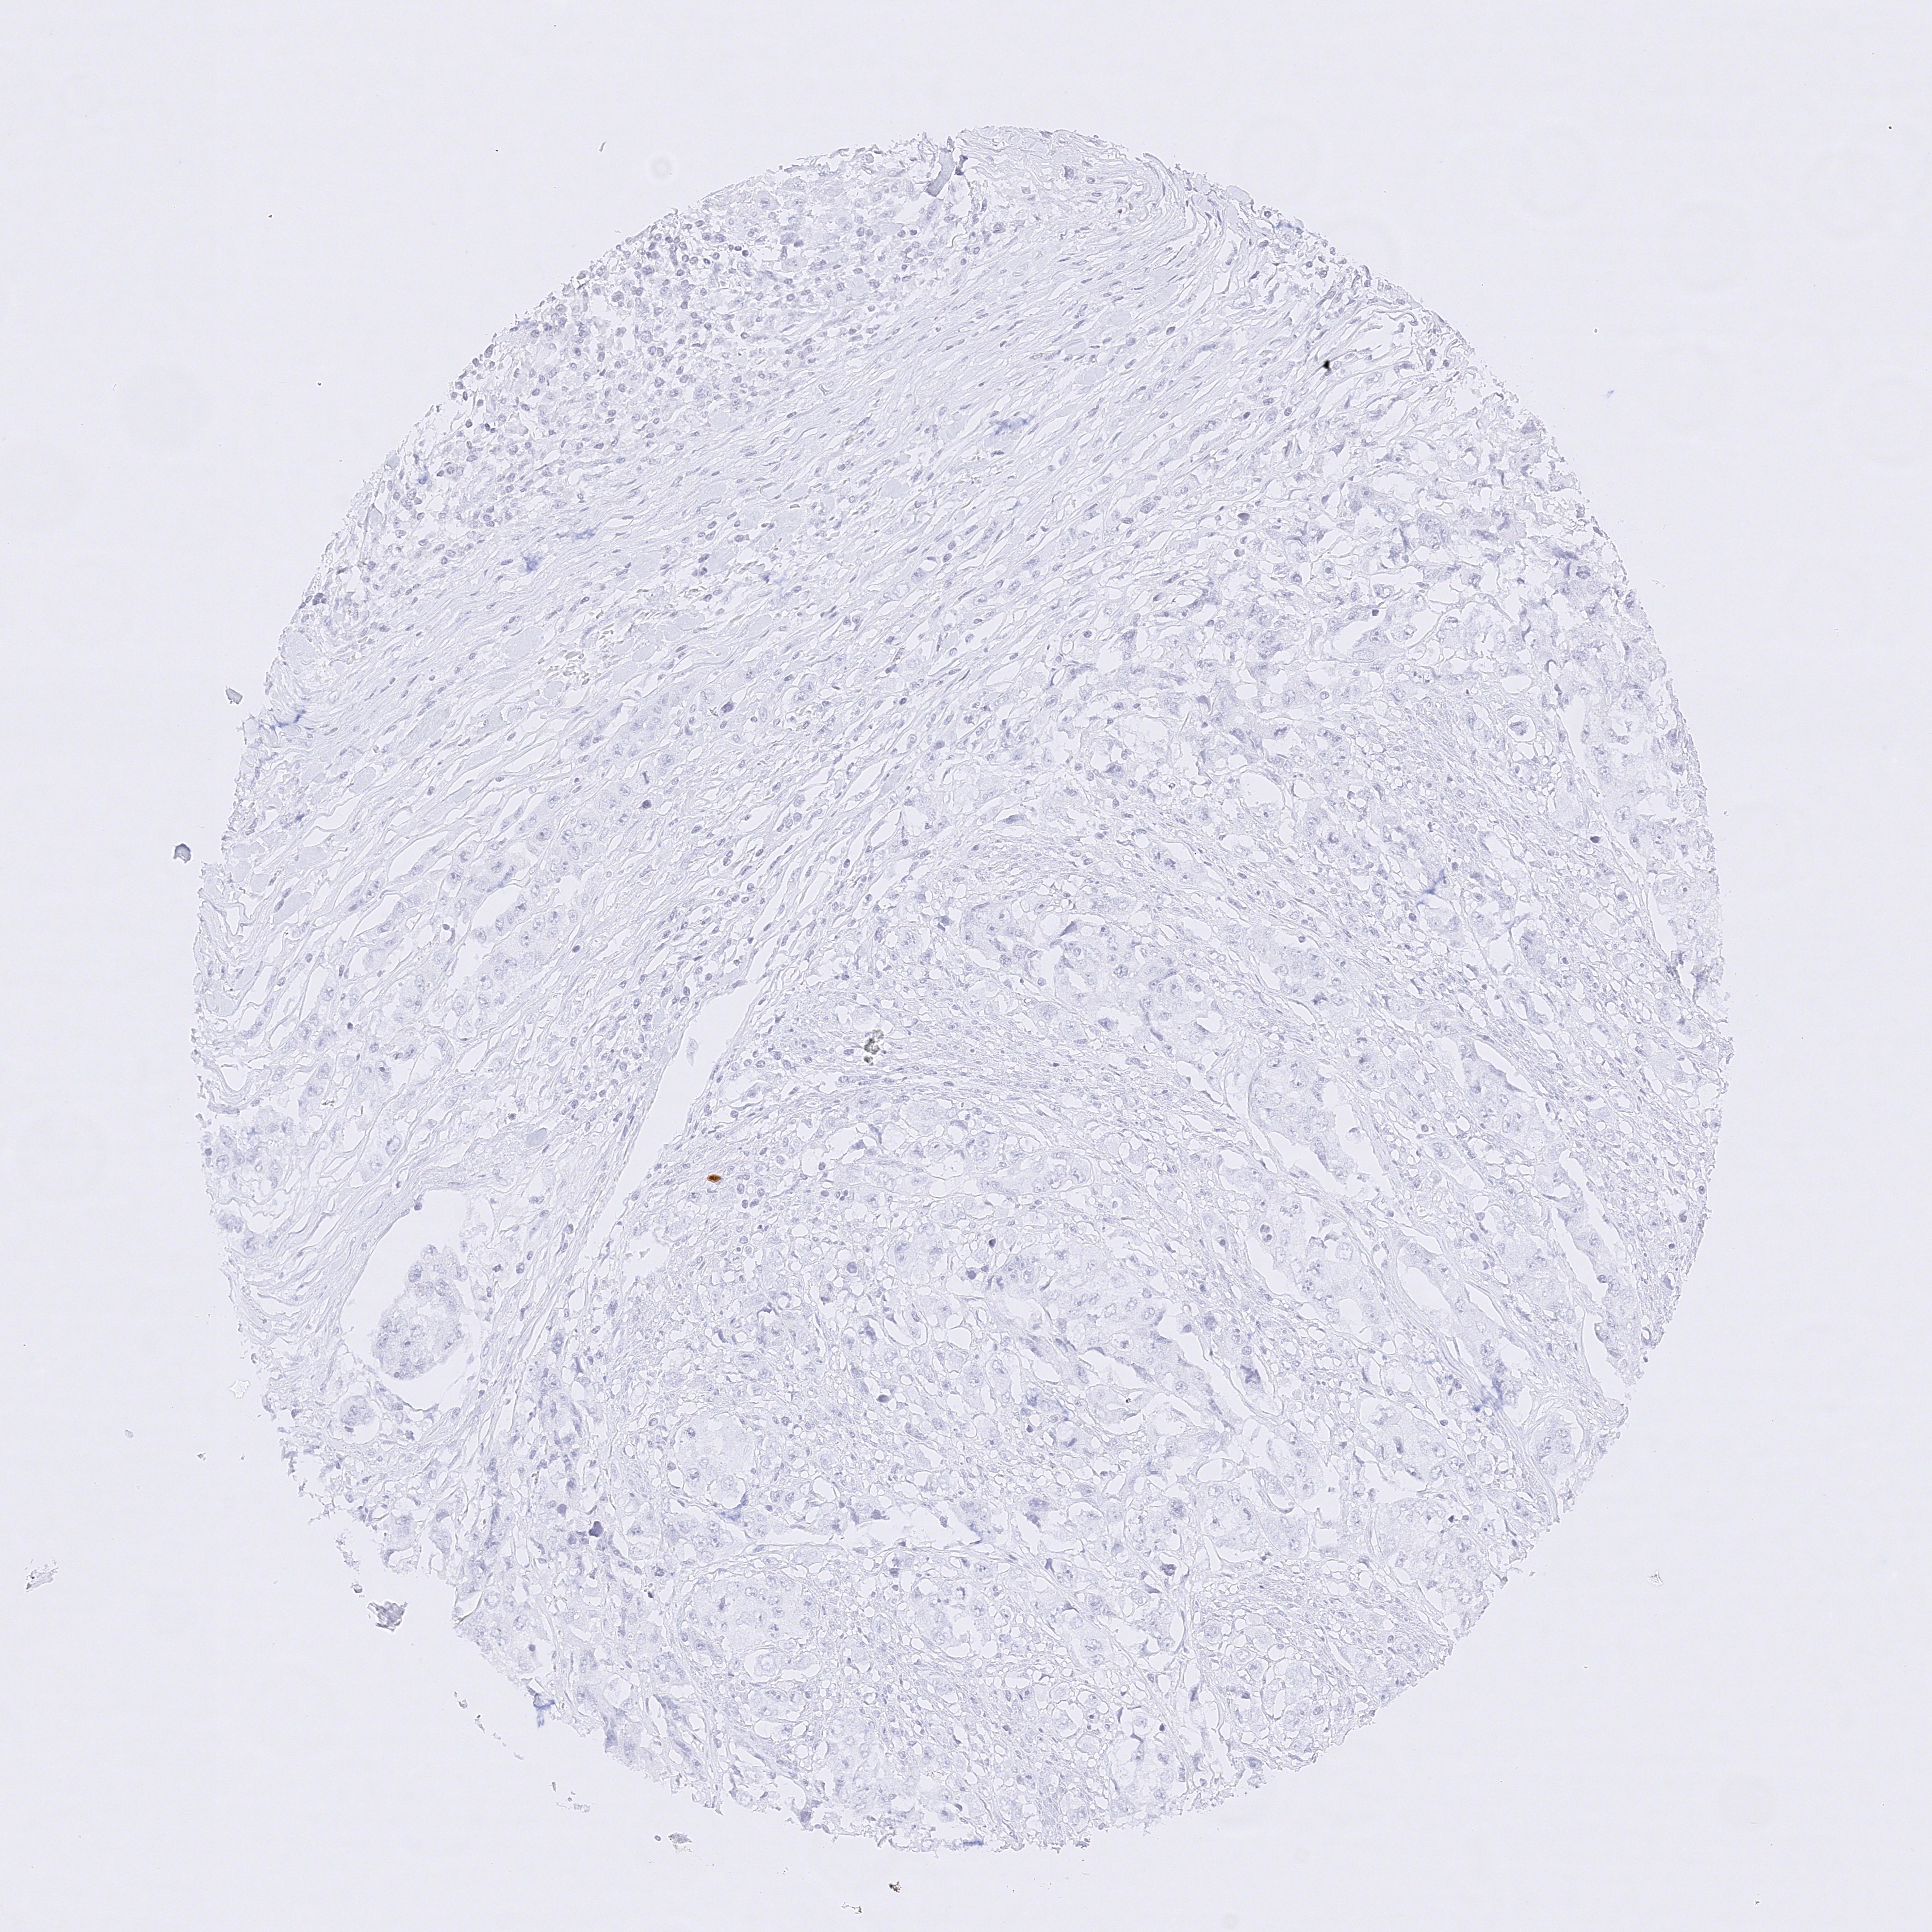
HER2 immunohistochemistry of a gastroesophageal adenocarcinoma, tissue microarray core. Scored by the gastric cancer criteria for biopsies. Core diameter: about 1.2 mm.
HER2 score: 0
Interpretation: negative